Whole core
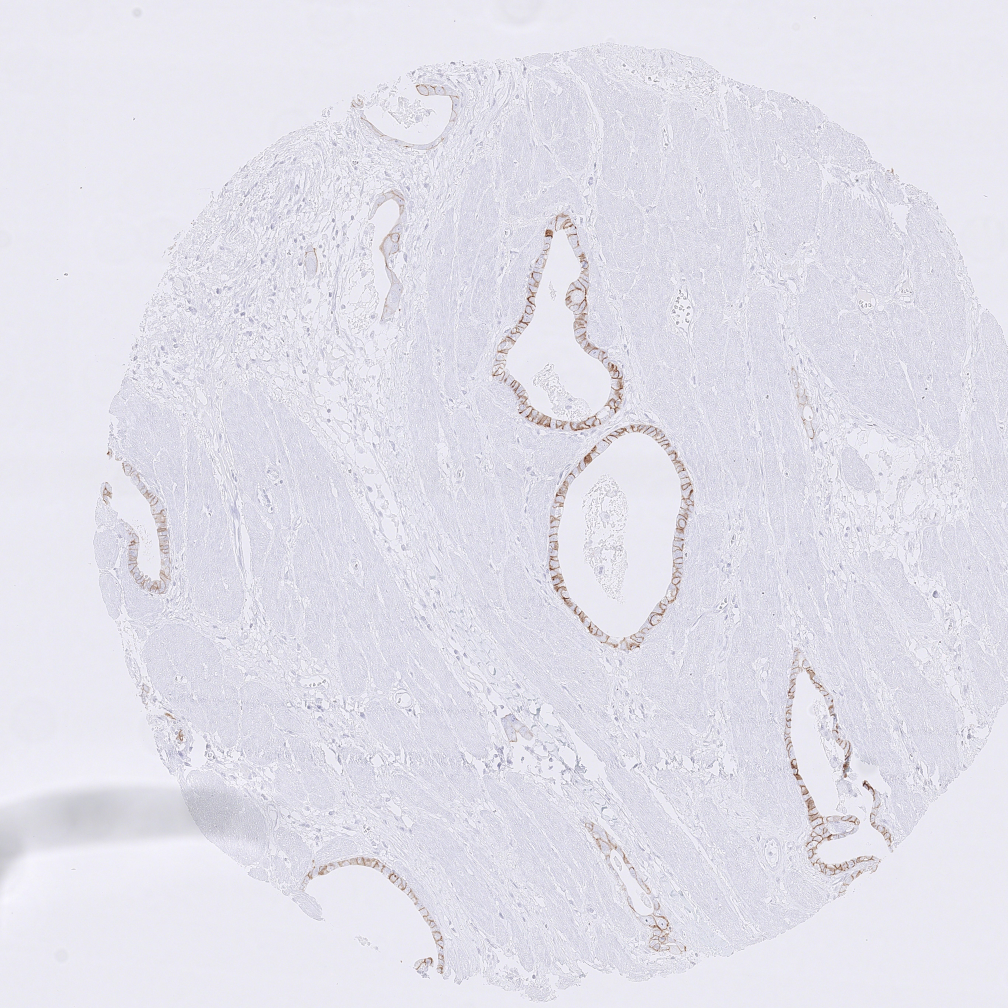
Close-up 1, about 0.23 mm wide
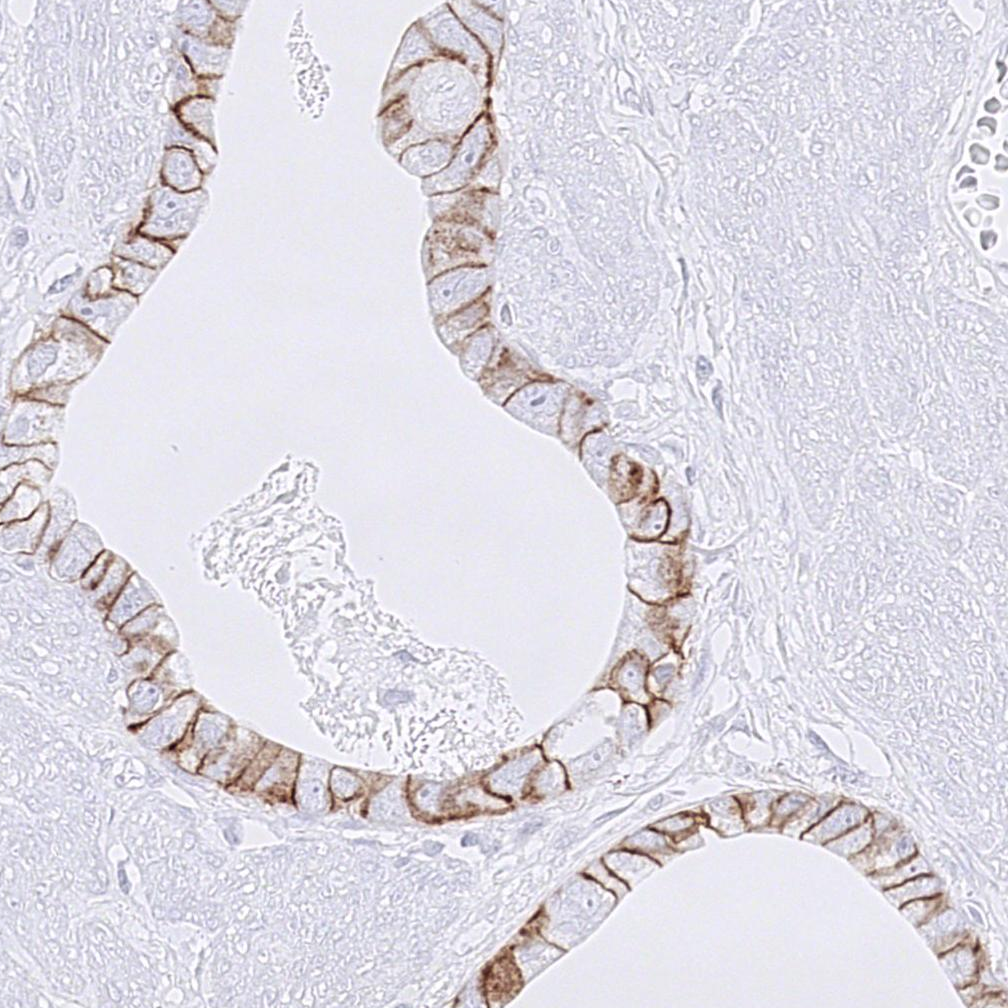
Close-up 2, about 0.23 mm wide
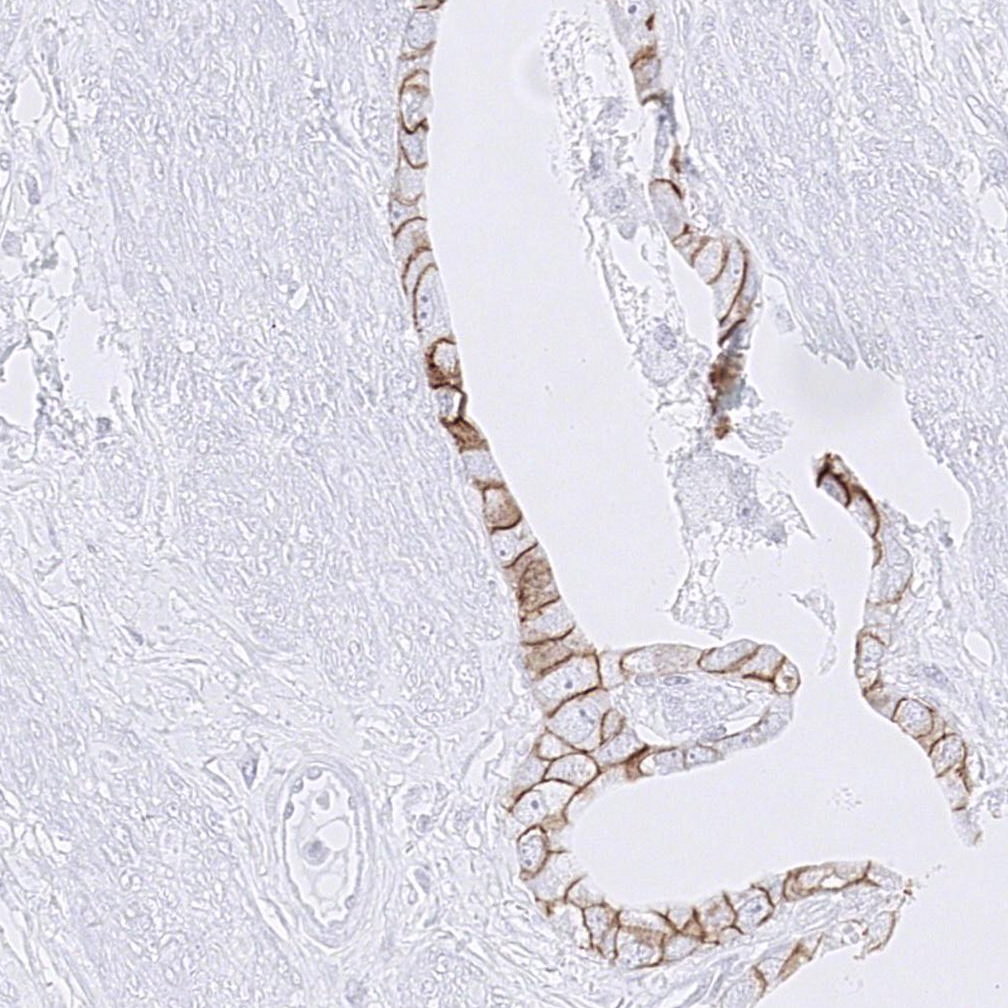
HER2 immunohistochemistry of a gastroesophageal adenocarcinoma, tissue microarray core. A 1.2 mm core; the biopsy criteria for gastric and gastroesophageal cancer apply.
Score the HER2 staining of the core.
HER2 score: 2+ (equivocal).
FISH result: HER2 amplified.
IHC 2+ with this result gives a final HER2 status of positive.